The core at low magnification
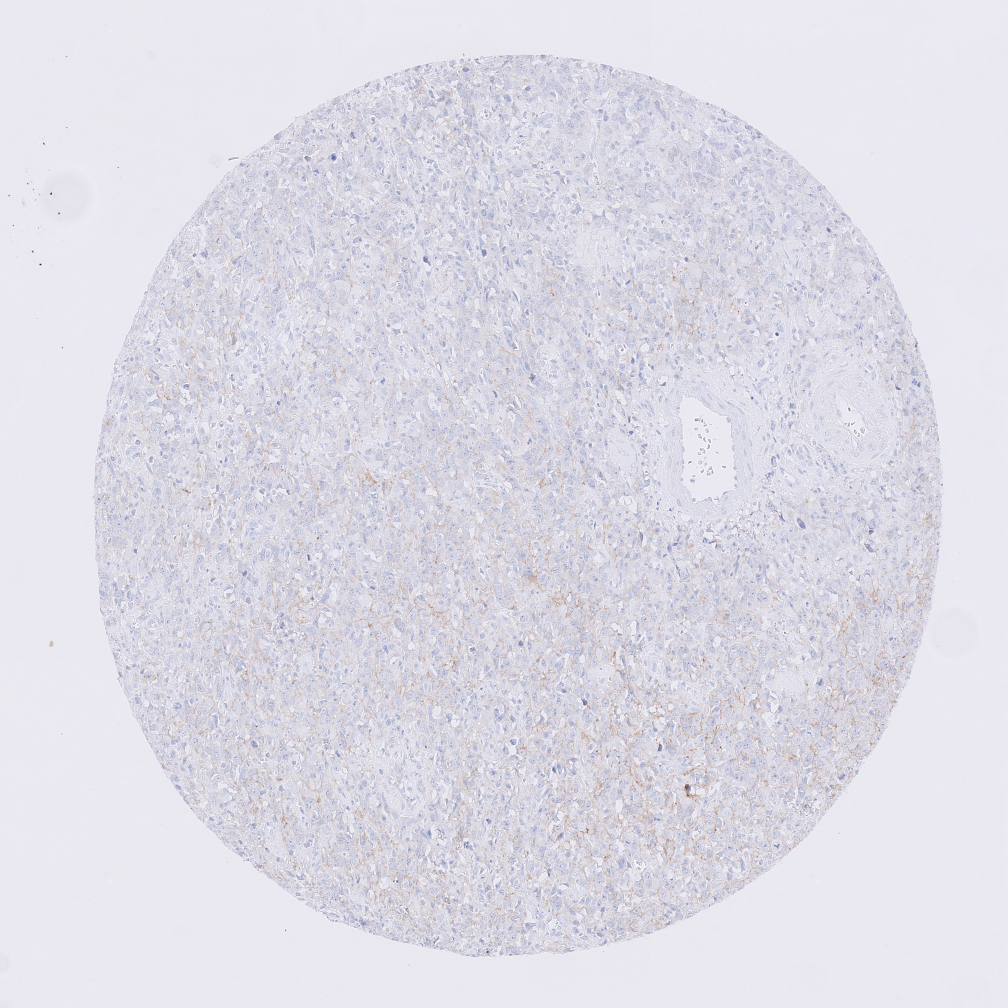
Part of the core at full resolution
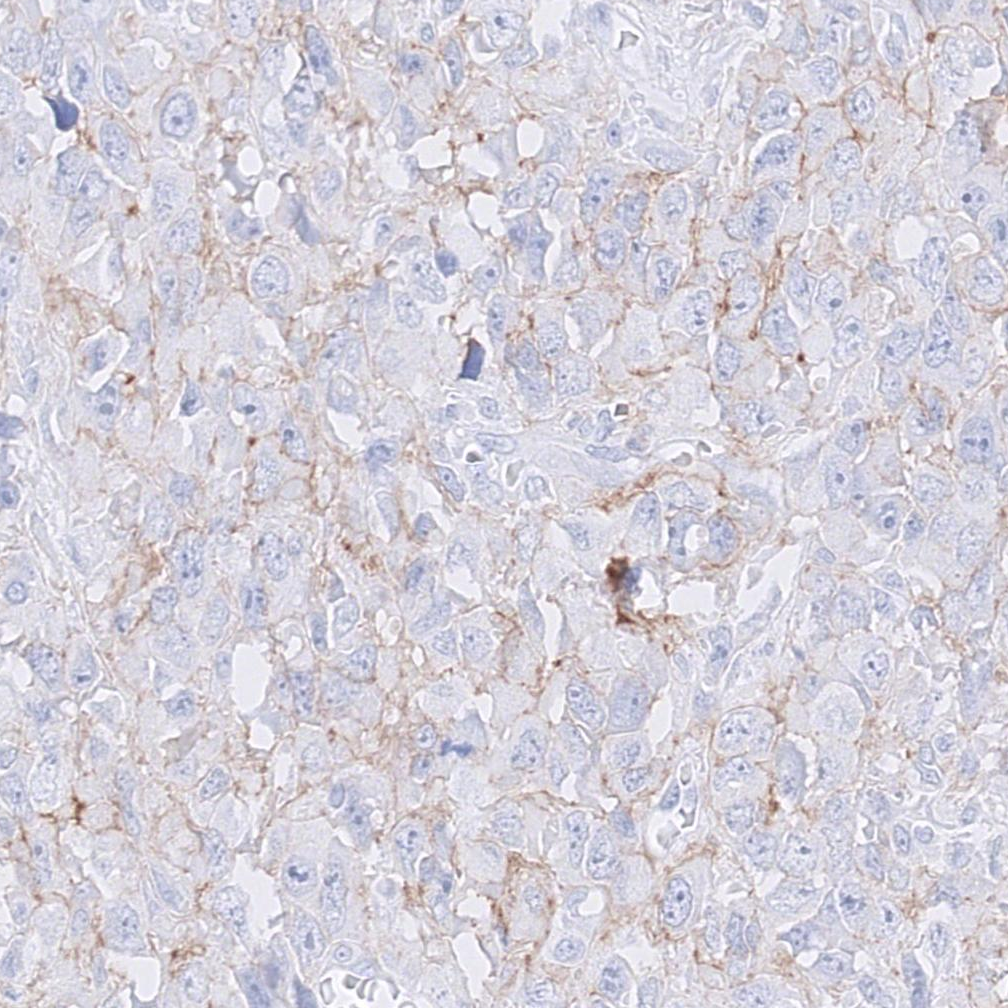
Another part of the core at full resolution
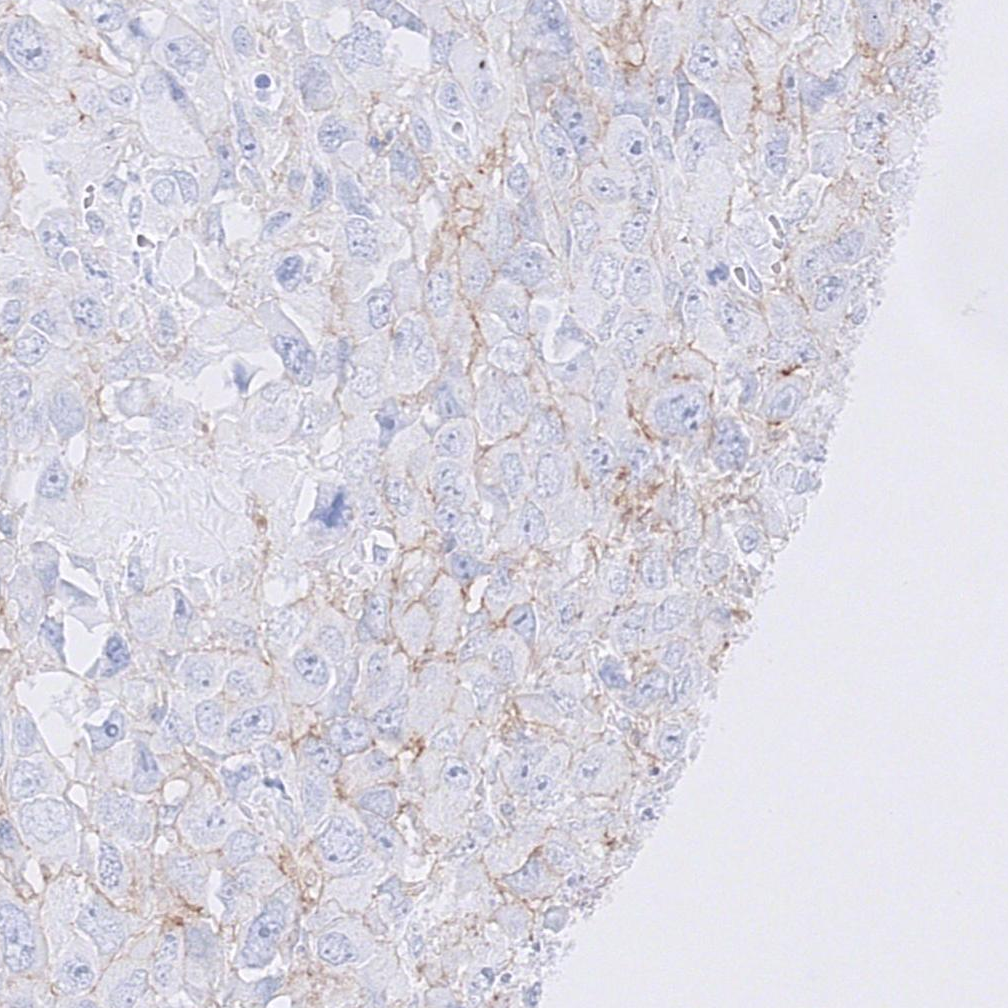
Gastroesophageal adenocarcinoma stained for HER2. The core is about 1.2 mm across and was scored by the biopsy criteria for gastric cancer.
IHC score: 0
Interpretation: negative